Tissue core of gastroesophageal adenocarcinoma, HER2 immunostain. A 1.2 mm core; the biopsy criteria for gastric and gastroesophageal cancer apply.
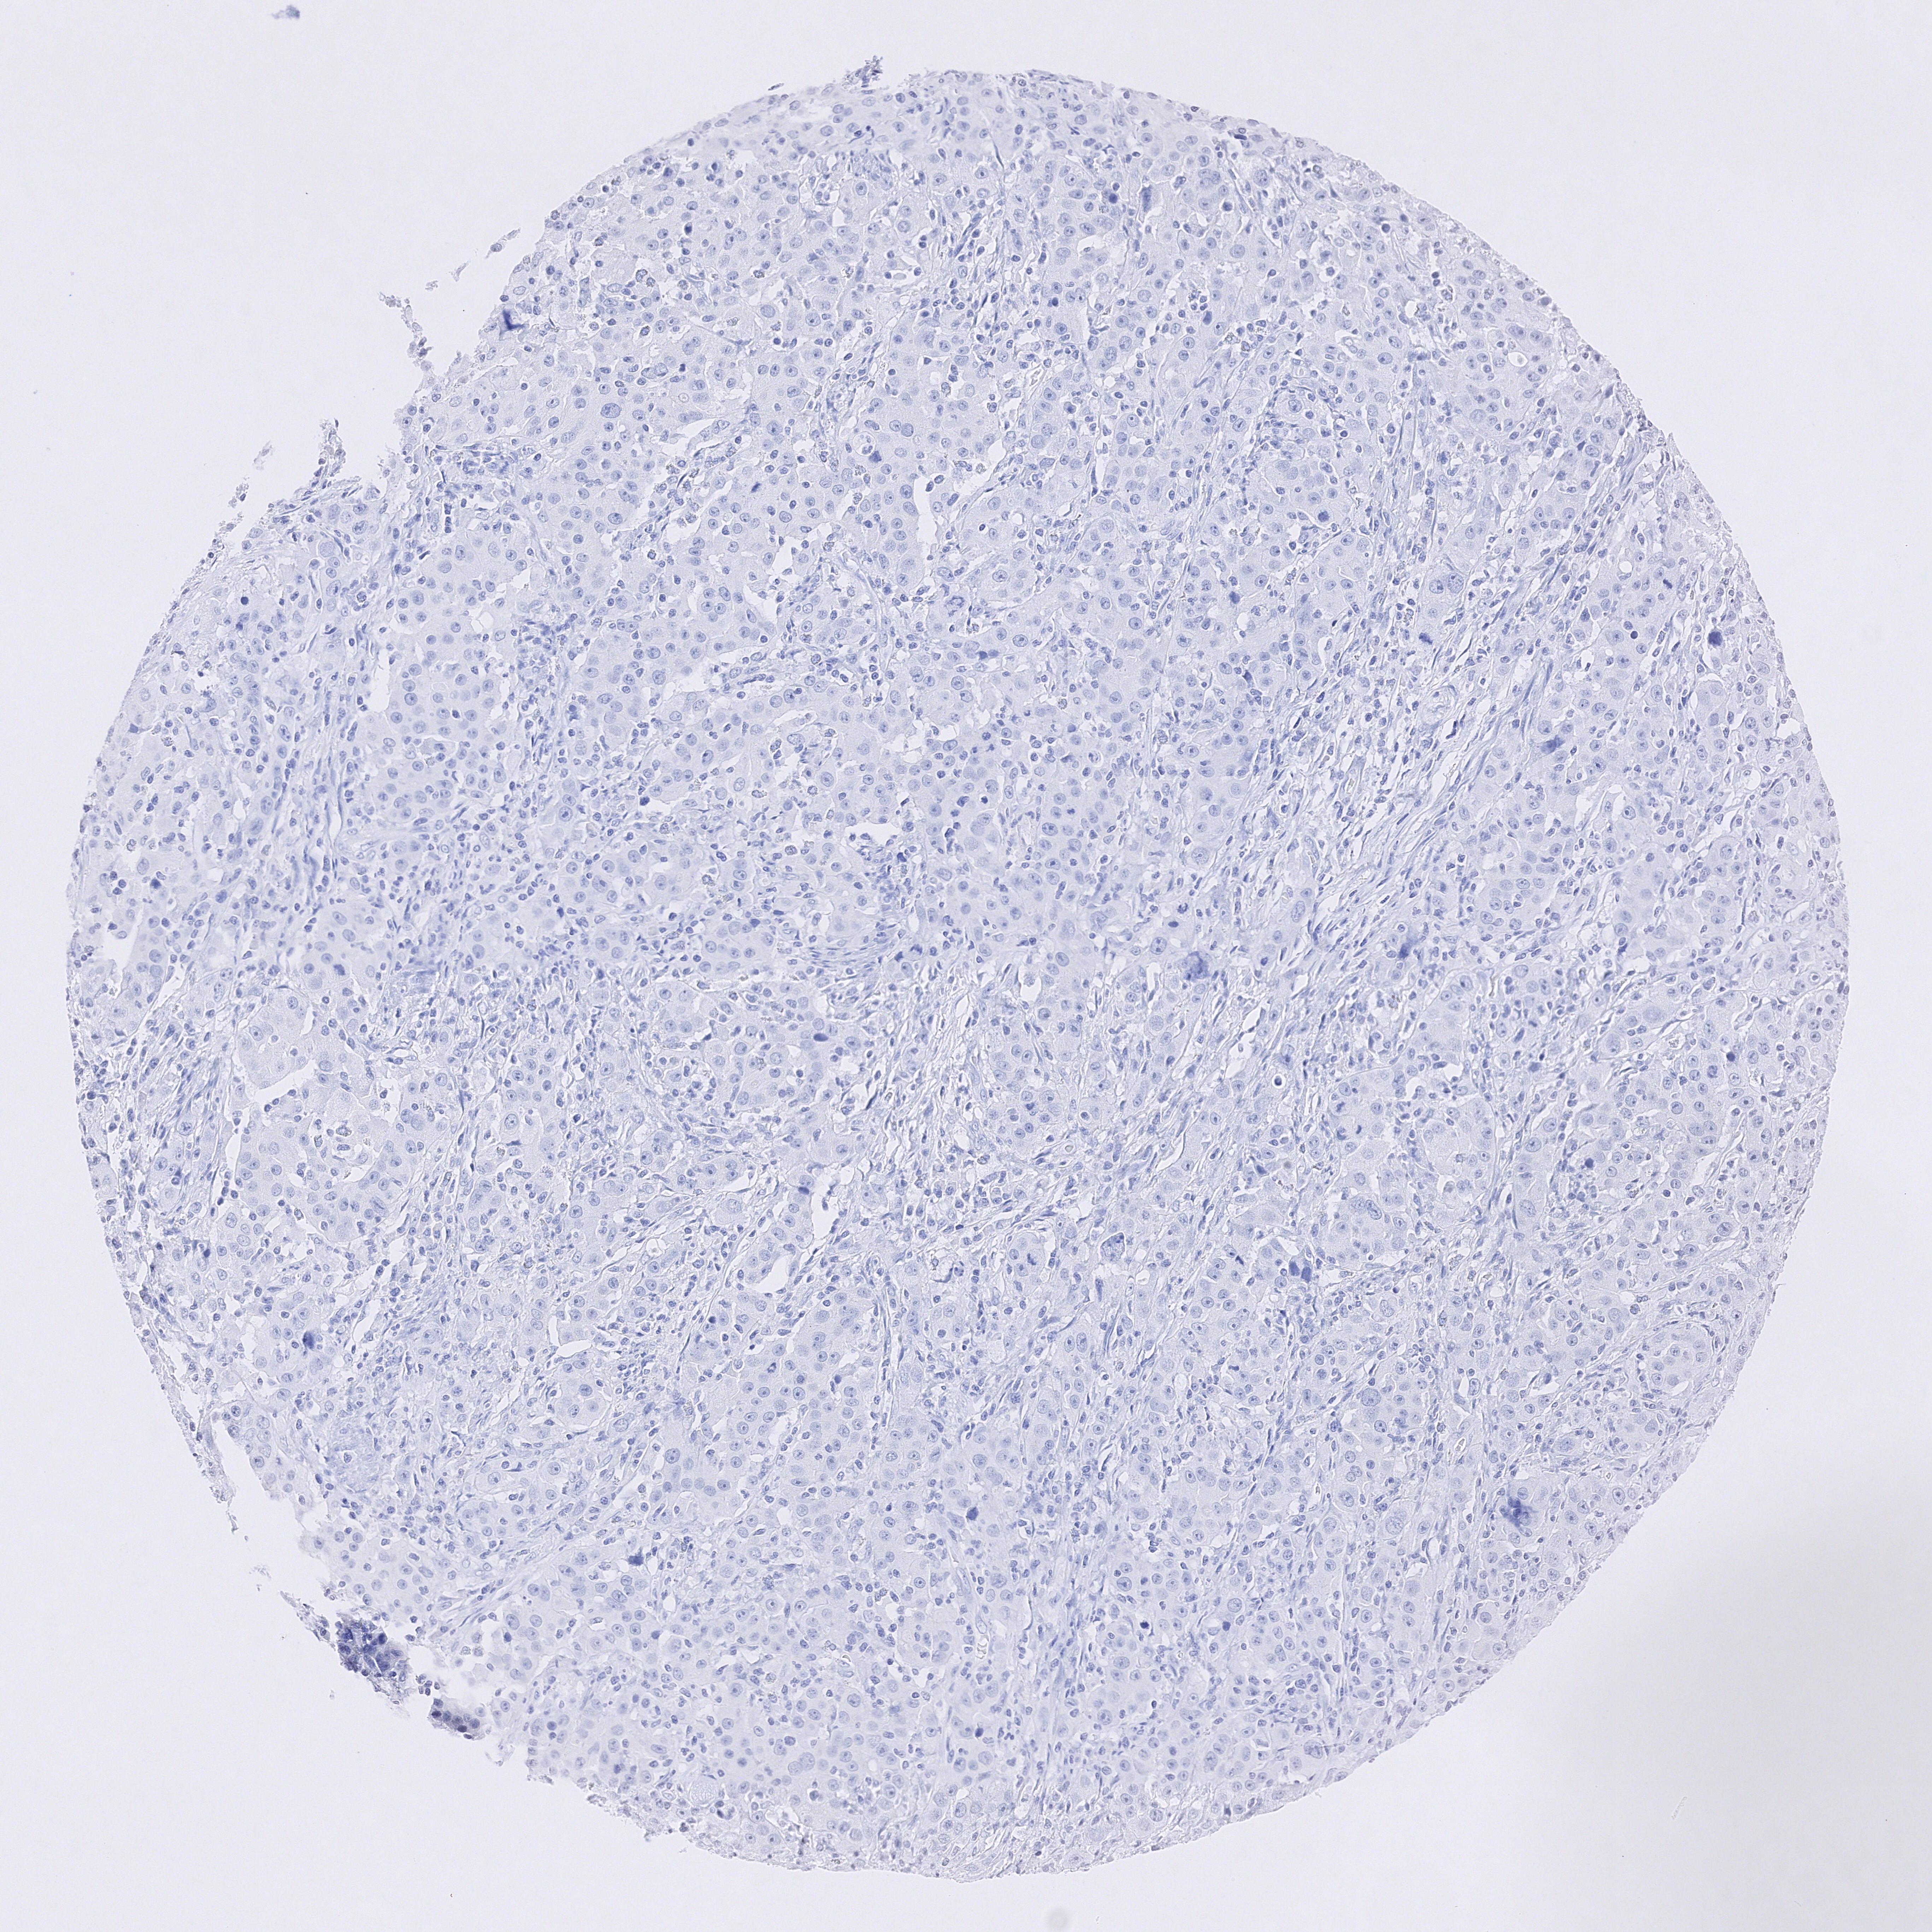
{"her2_ihc_score": "0", "interpretation": "negative"}